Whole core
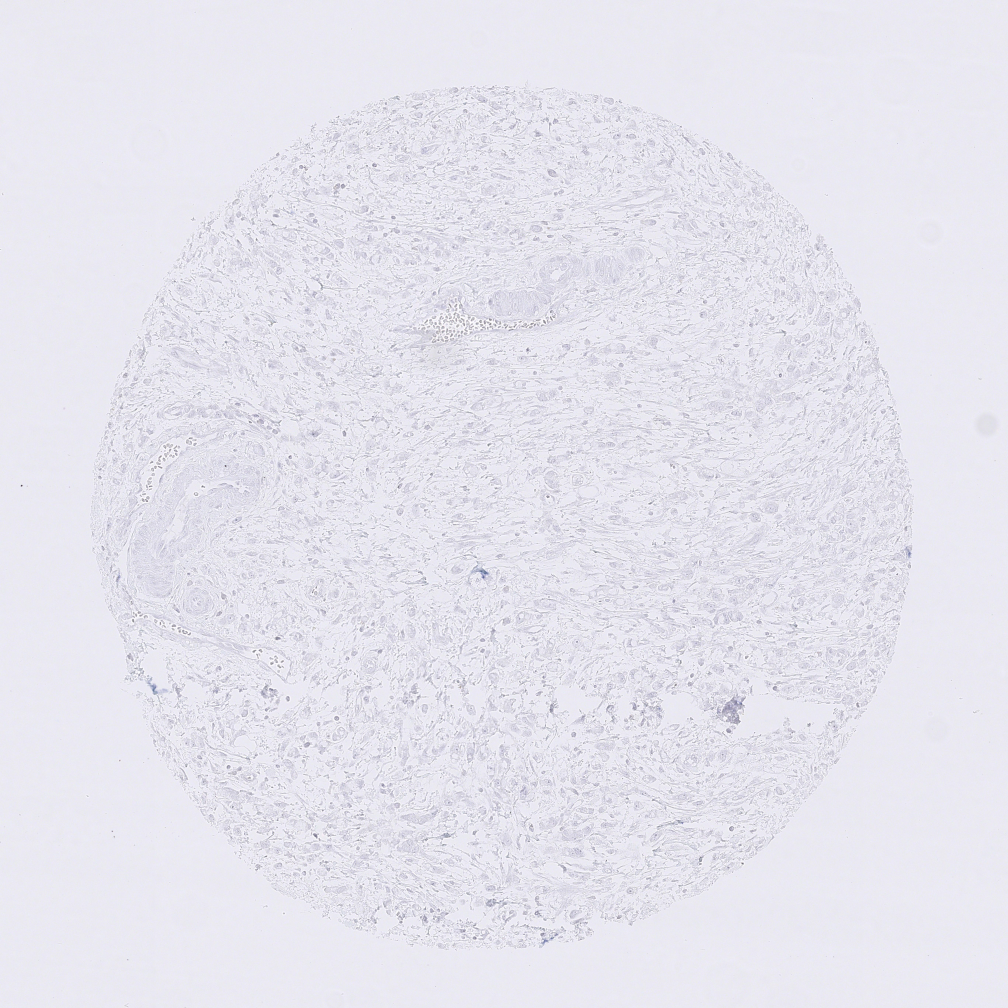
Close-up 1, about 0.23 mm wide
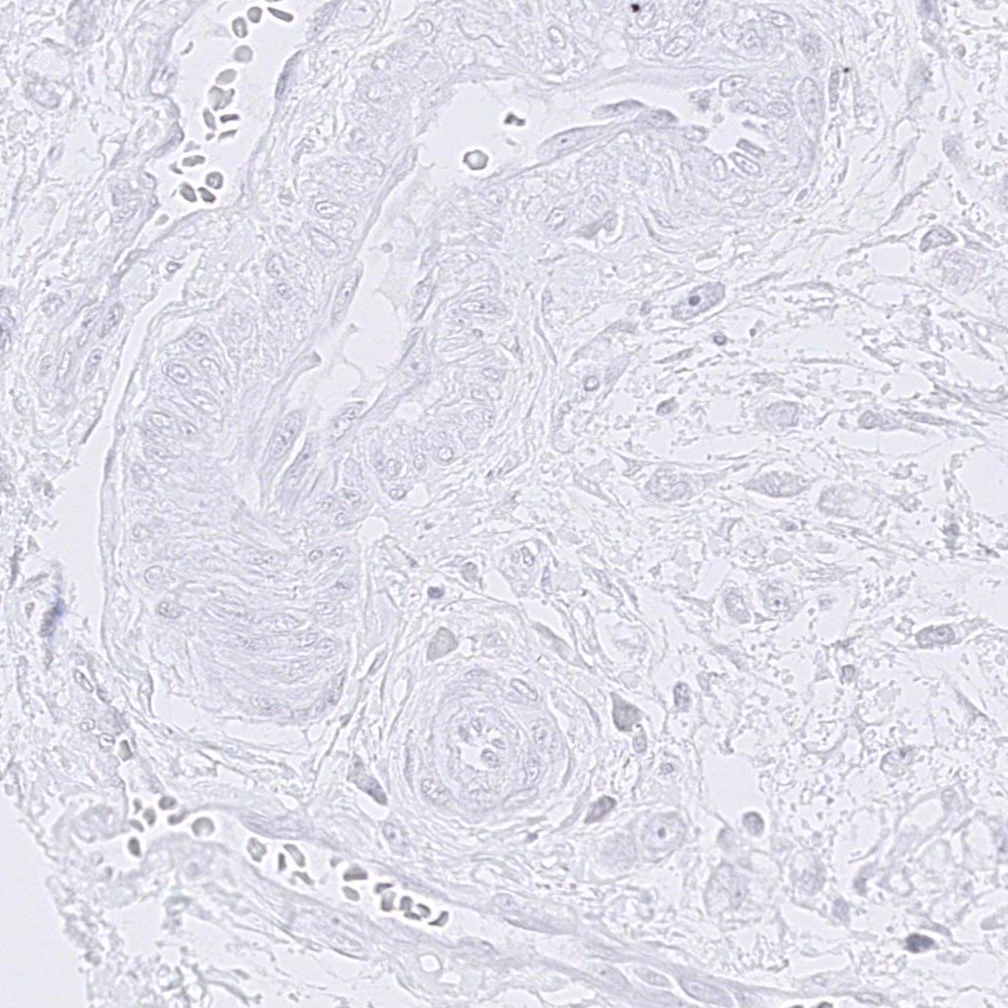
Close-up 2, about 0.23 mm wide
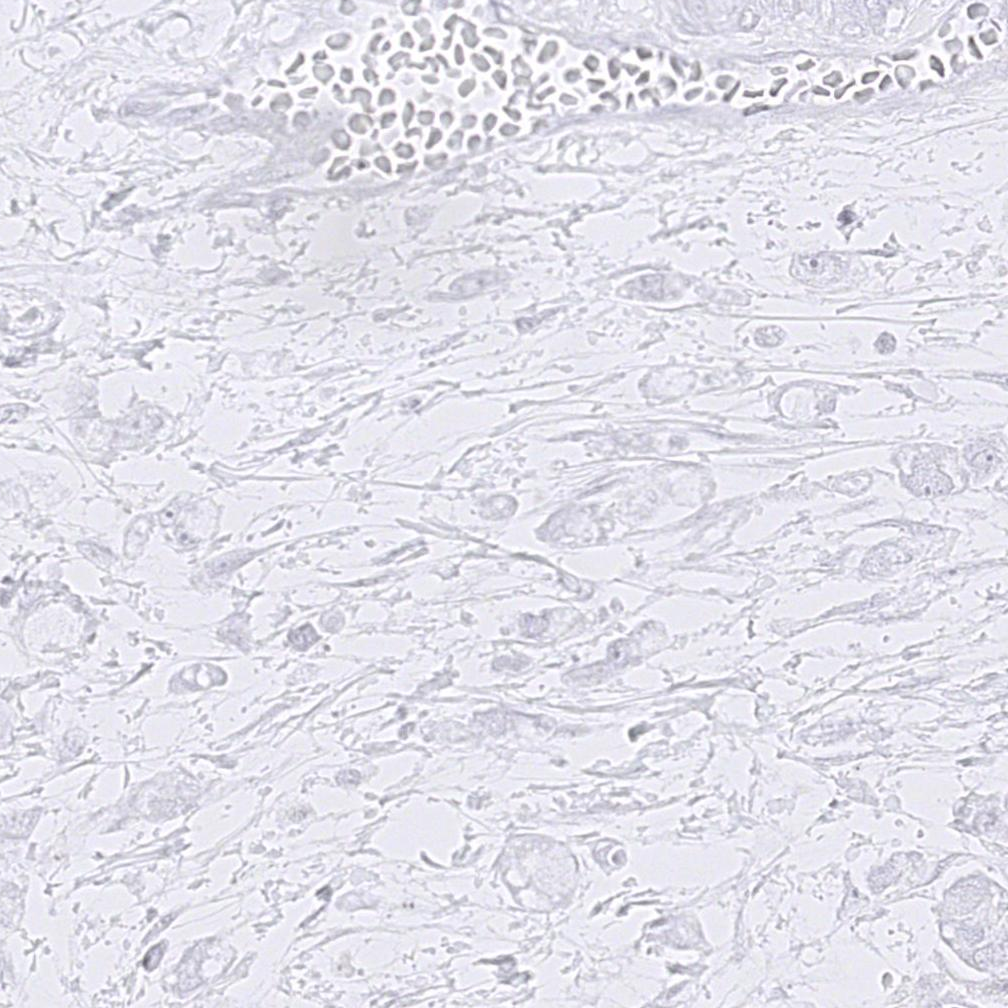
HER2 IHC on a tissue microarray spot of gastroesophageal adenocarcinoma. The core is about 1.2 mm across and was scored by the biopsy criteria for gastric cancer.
IHC score 0, defined as no membrane staining, or staining in fewer than 5 tumor cells. The result is negative.